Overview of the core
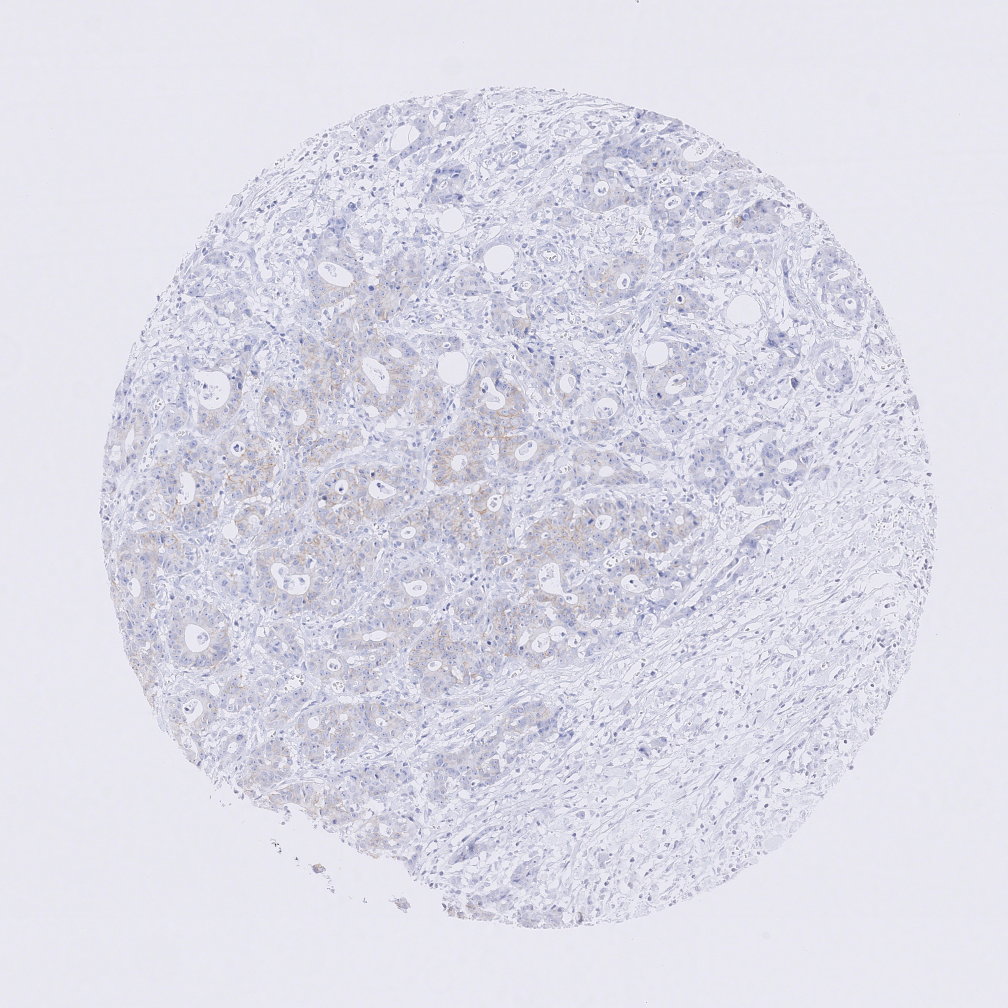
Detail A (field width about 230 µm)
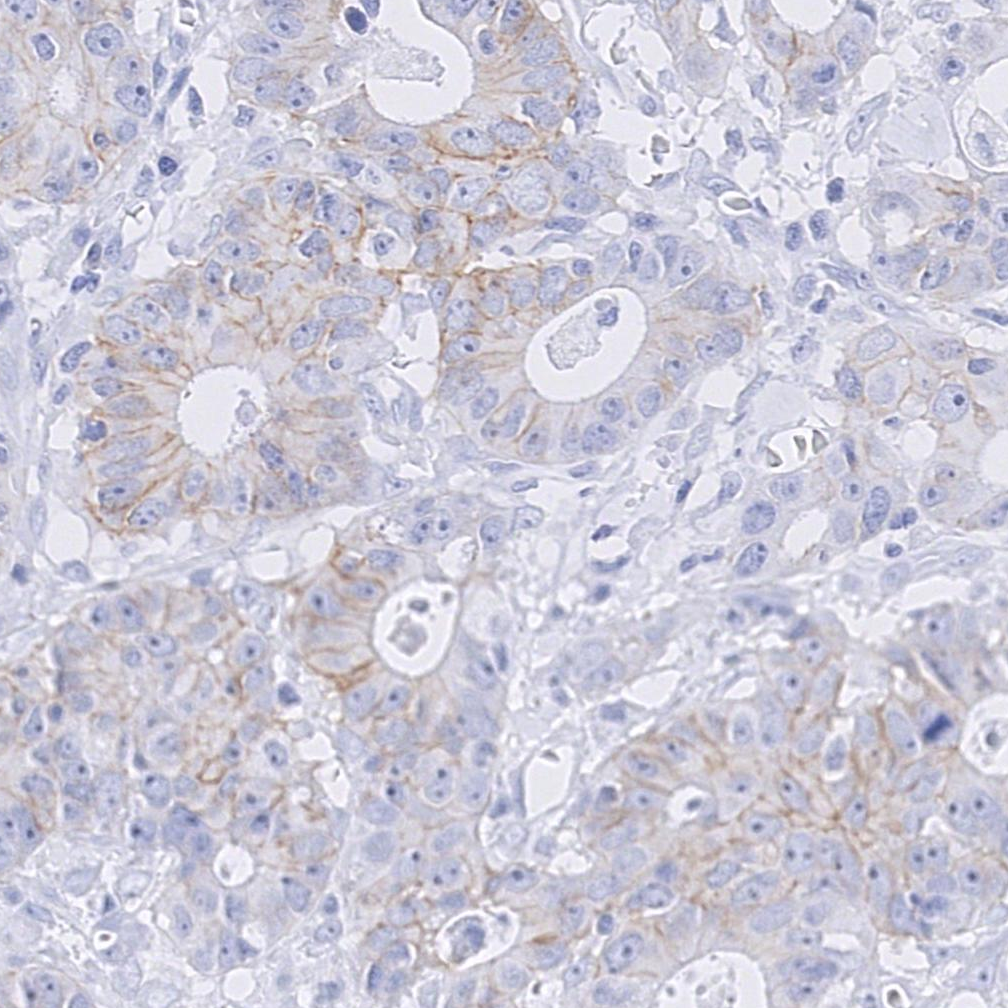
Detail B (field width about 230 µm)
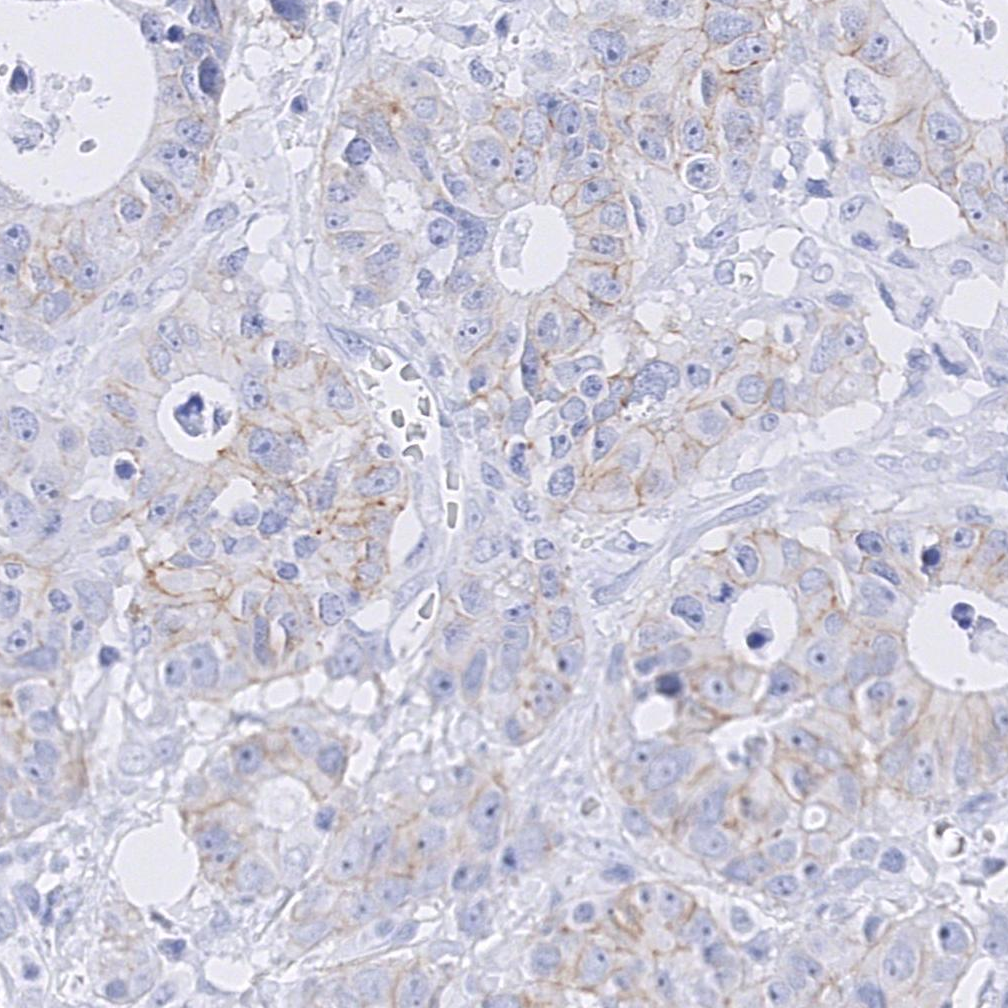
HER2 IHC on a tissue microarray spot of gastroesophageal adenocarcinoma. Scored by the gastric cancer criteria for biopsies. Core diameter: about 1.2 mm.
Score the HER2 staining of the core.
Score 2+, which is equivocal.
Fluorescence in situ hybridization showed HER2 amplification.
Final HER2 status: positive.